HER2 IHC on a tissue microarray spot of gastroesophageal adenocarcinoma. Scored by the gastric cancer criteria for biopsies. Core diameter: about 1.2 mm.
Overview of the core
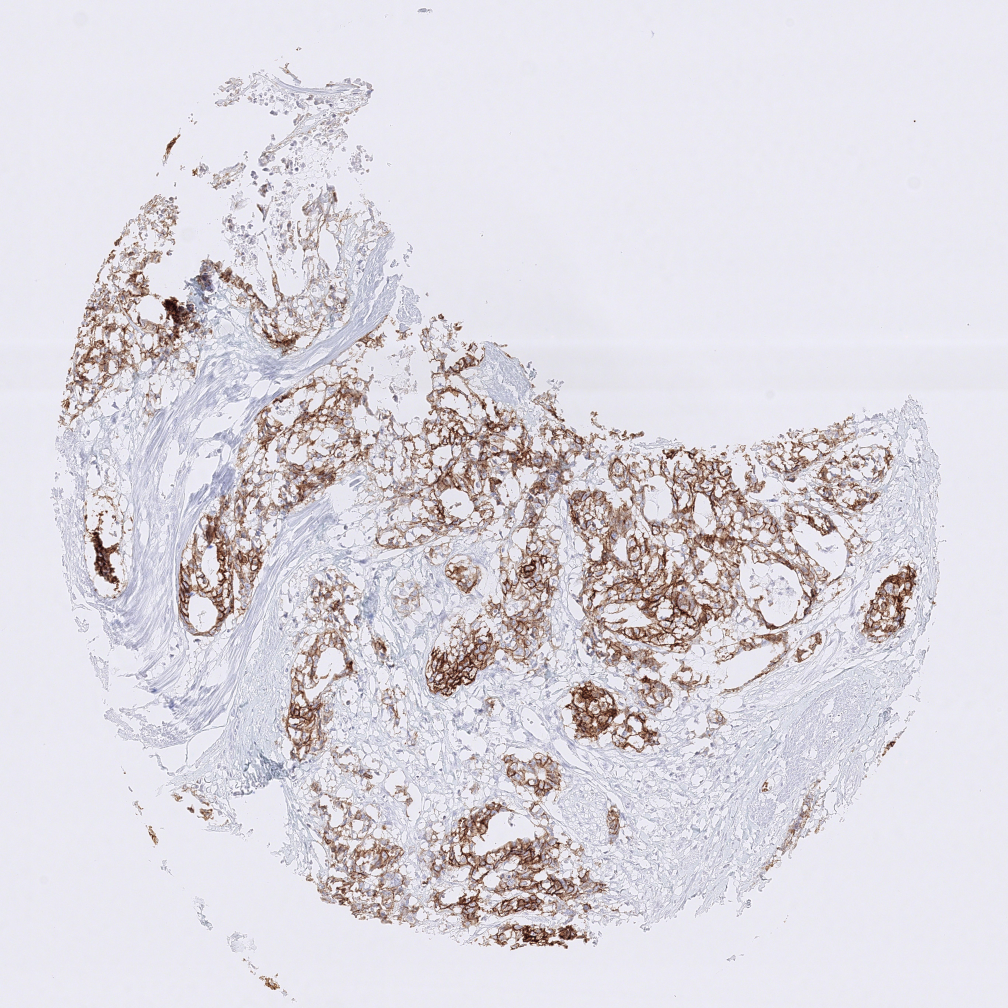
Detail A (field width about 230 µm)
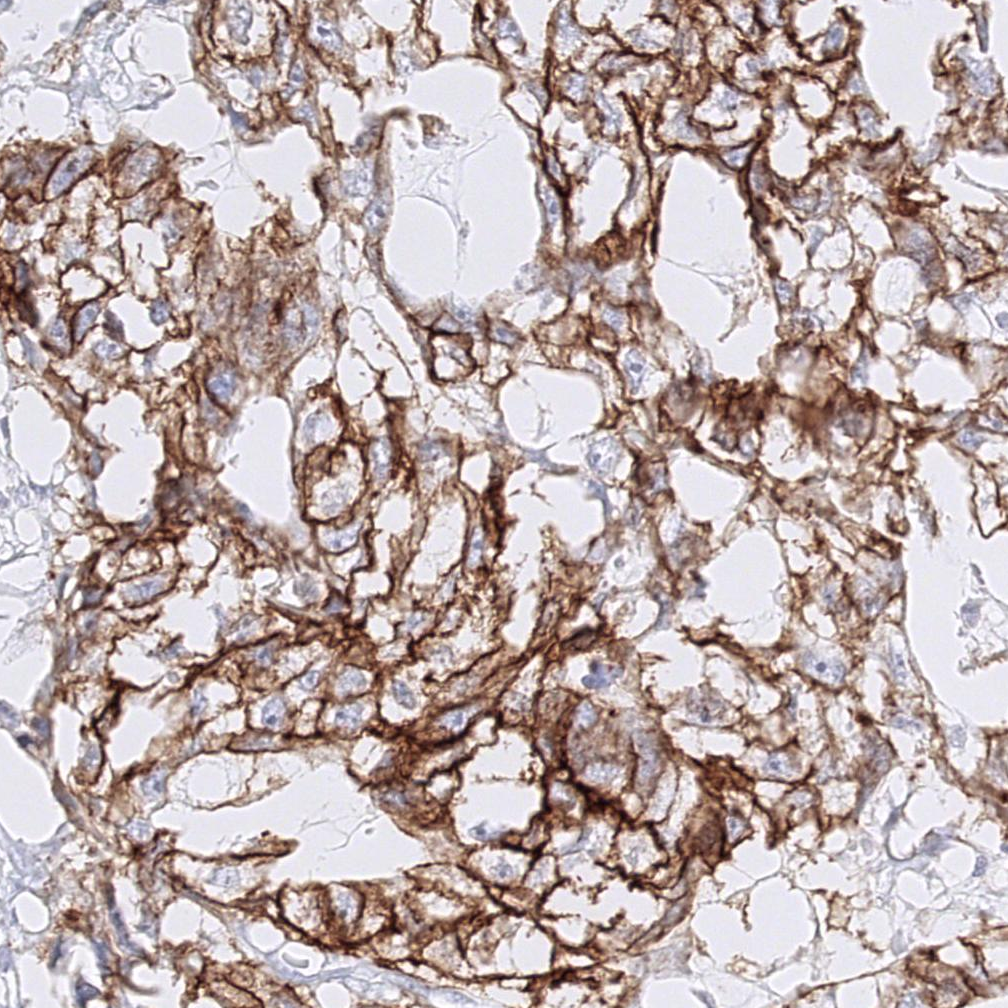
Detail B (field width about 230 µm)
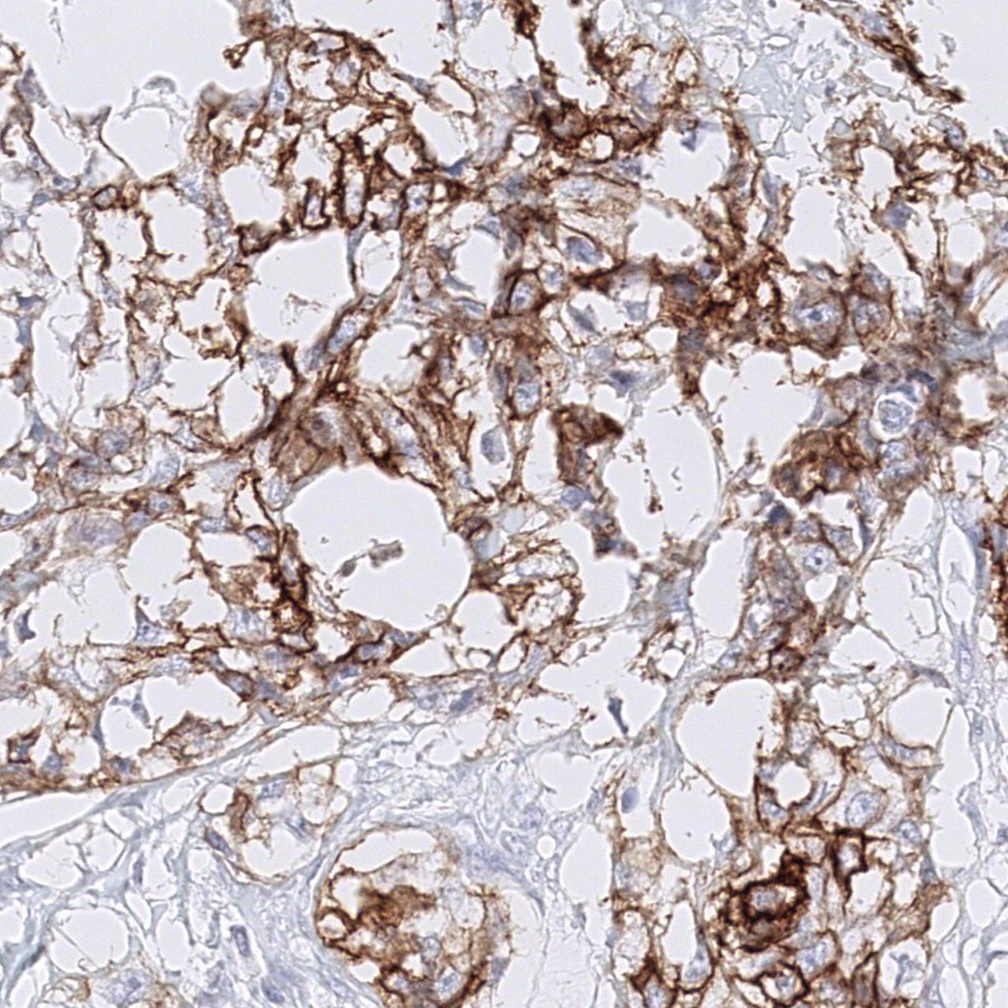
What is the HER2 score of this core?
HER2 score: 3+, positive. This score means a cluster of 5 or more tumor cells with strong membrane staining, complete, basolateral or lateral.